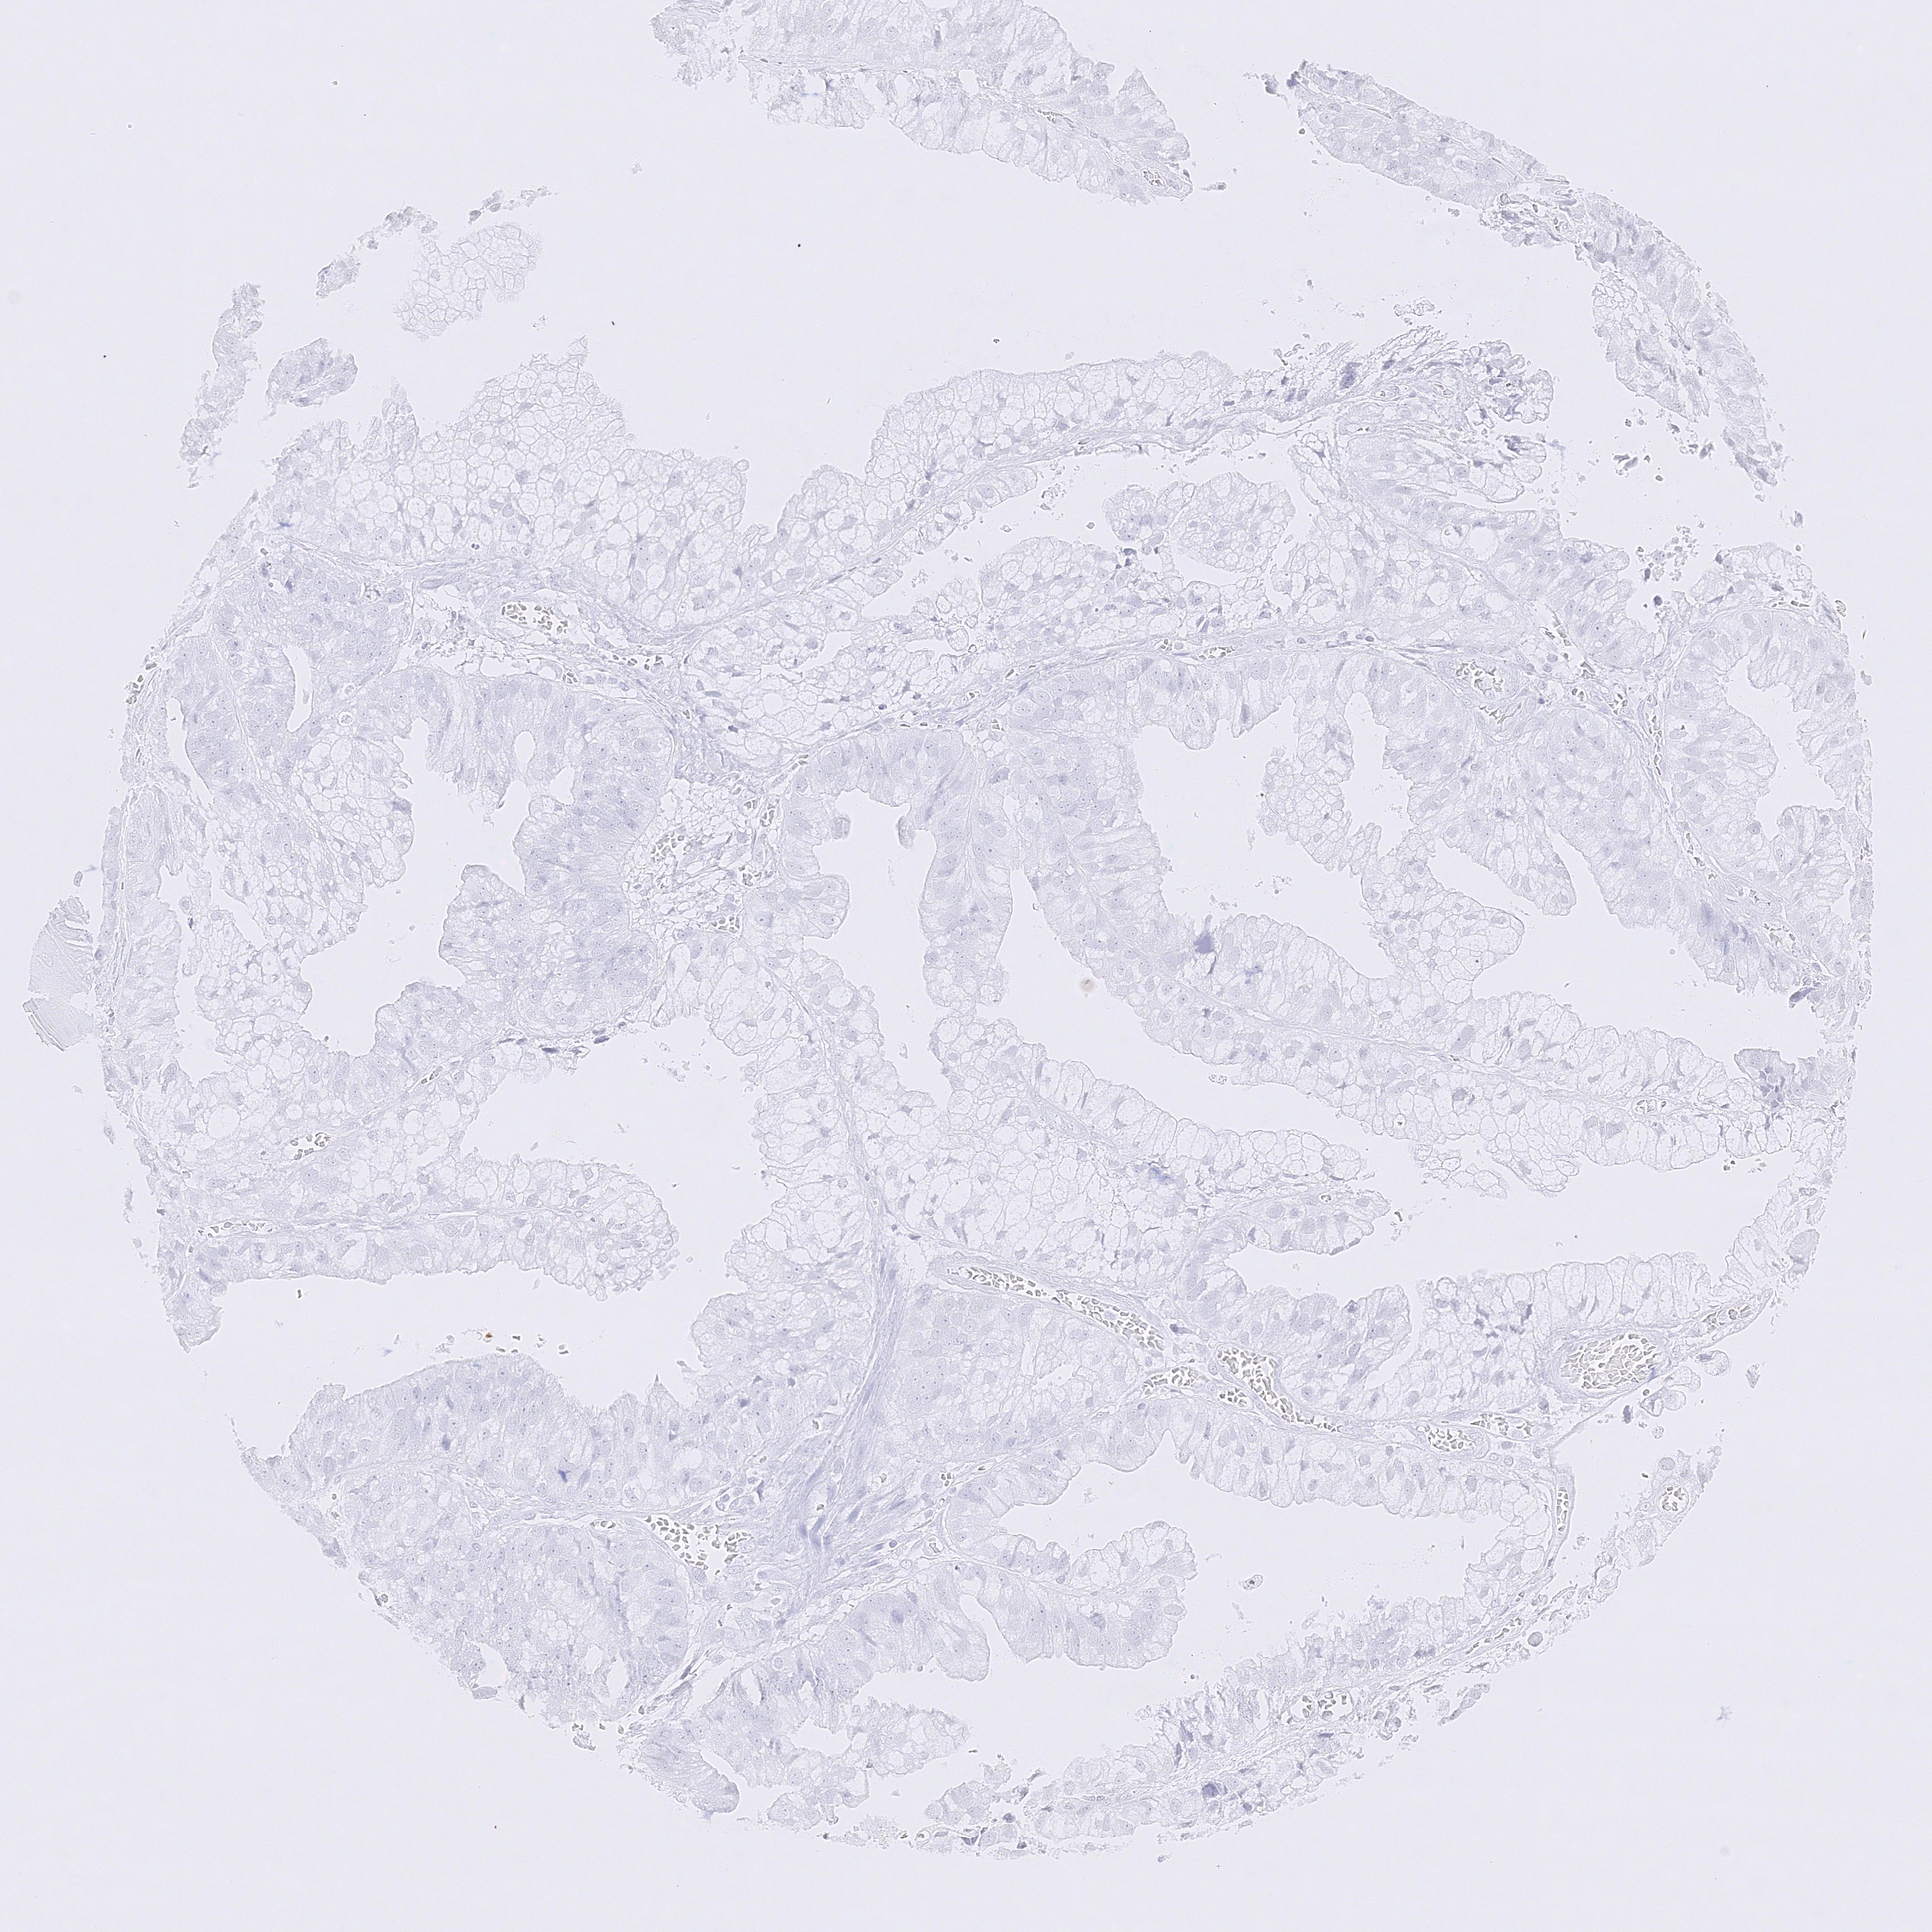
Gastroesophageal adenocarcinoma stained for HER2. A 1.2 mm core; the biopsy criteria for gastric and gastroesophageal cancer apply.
HER2 IHC score: 0, negative. This score means no membrane staining, or staining in fewer than 5 tumor cells.